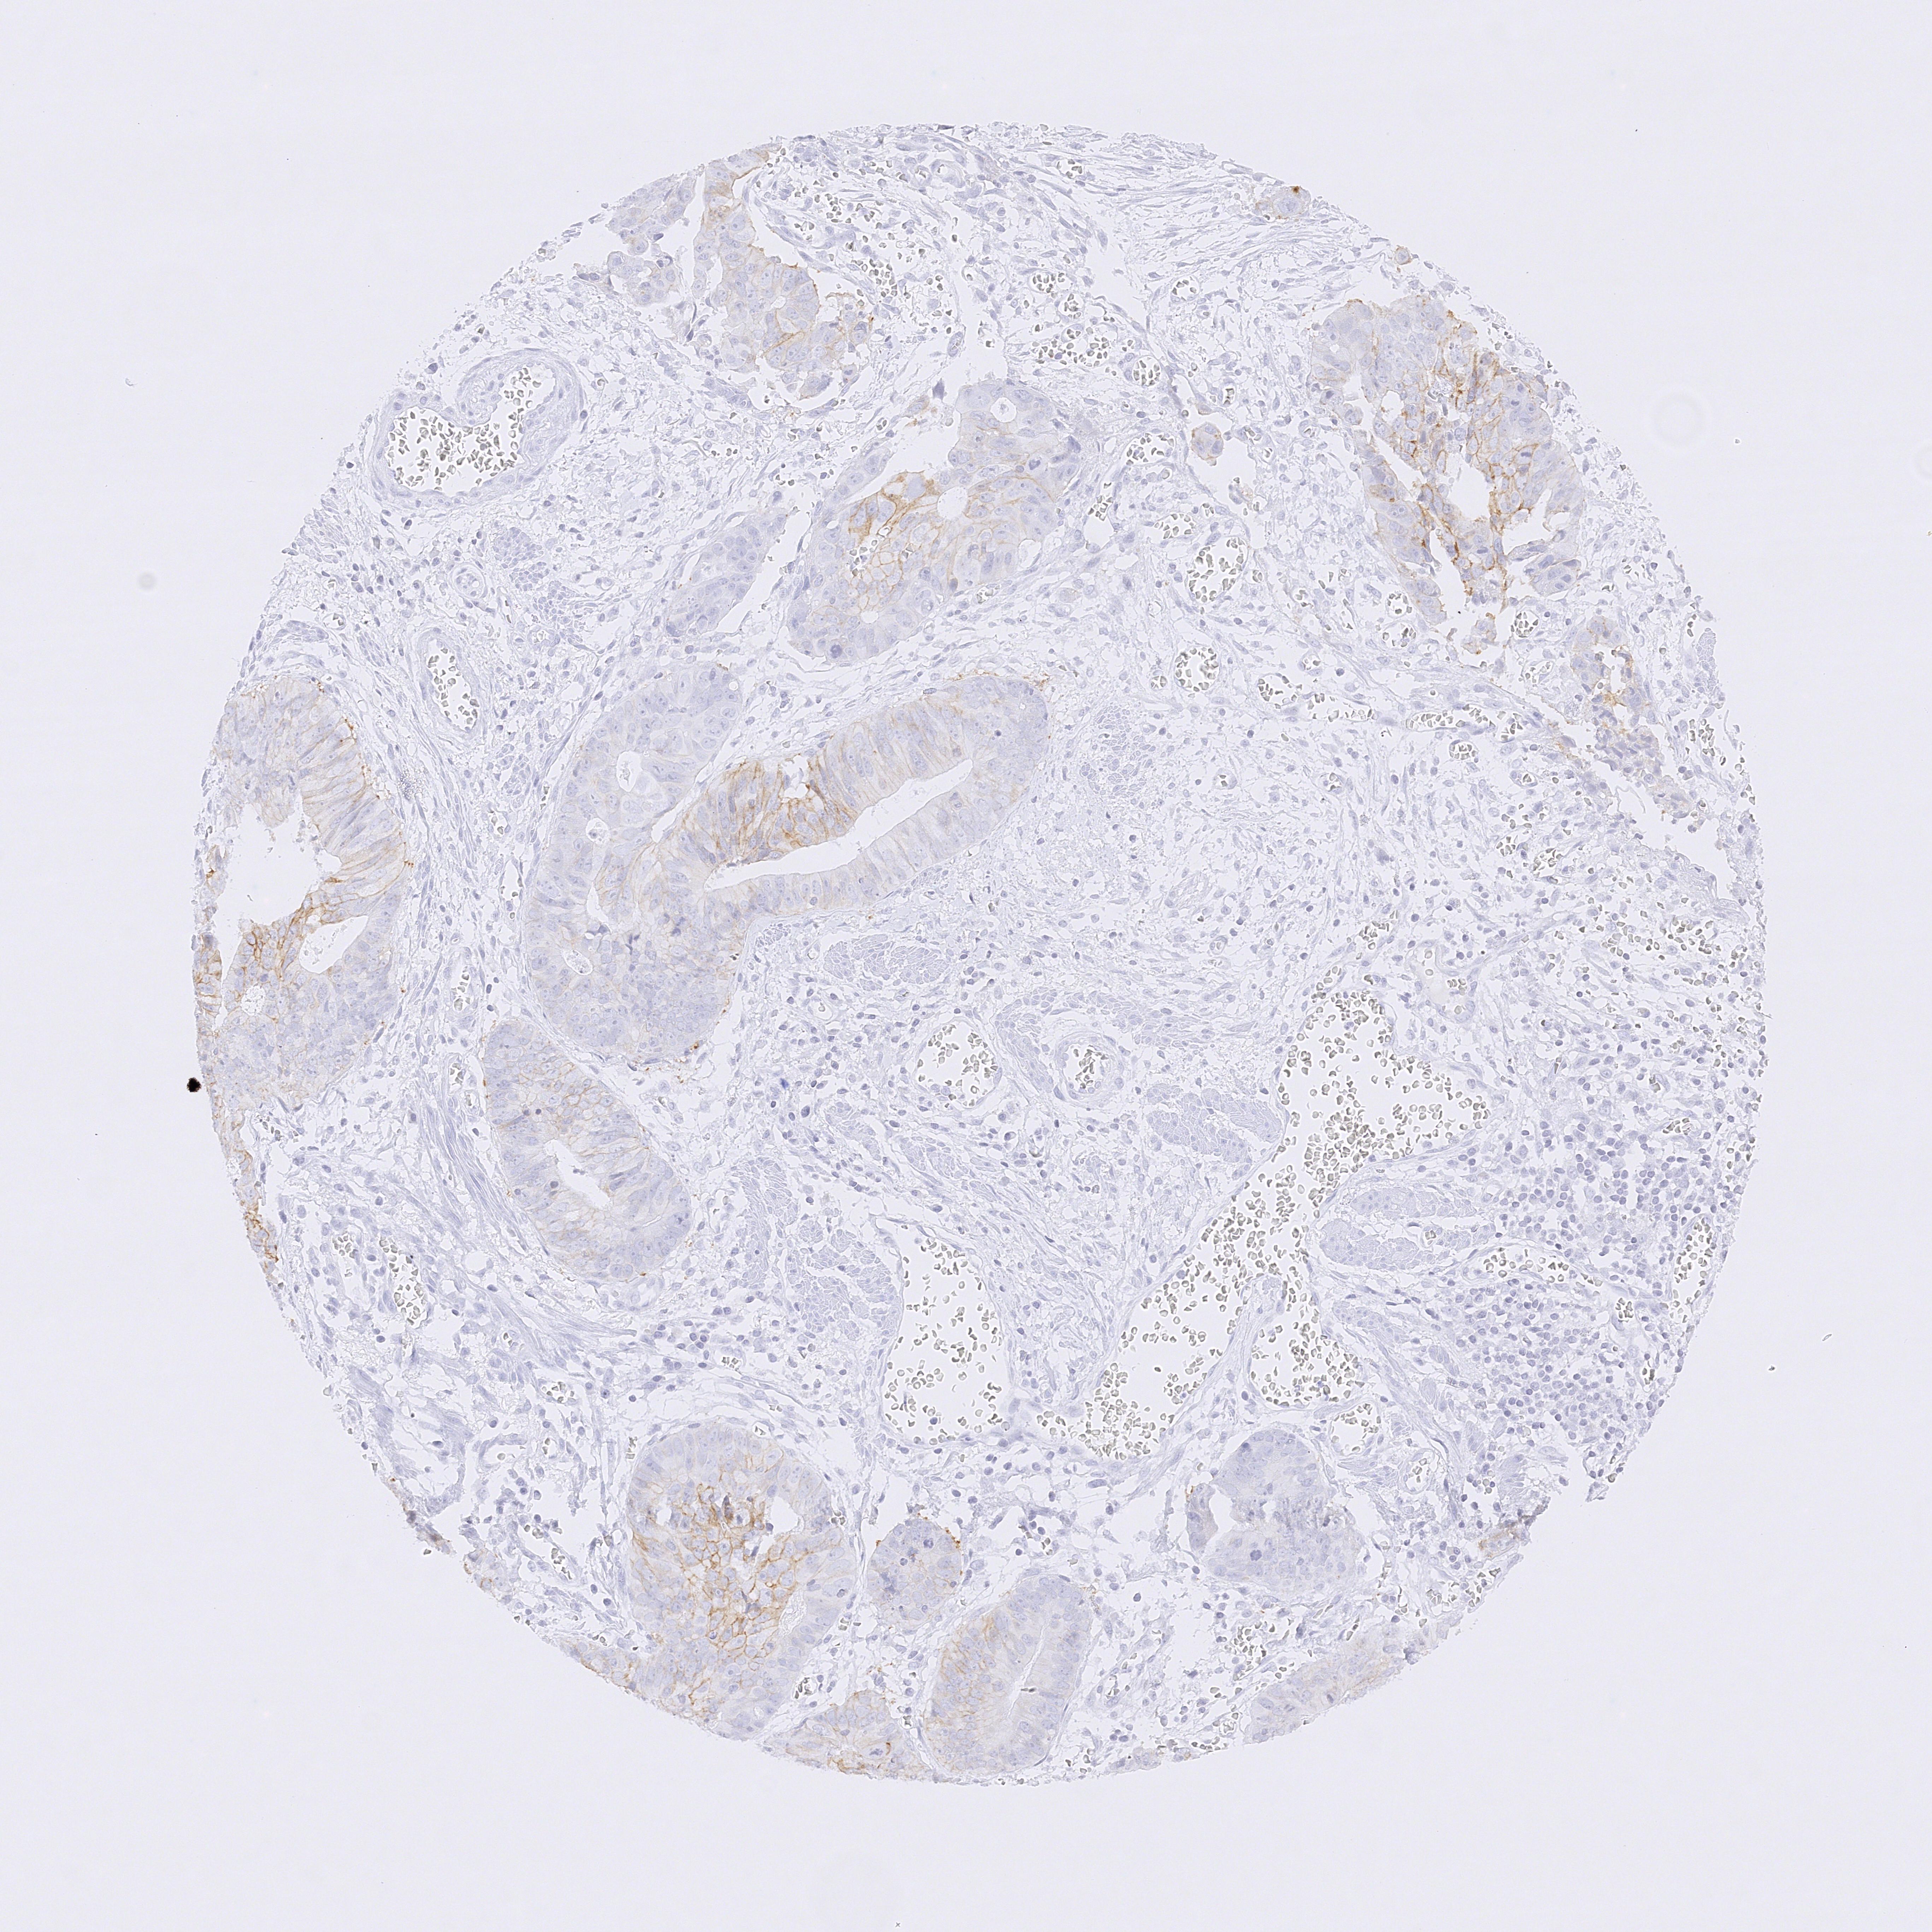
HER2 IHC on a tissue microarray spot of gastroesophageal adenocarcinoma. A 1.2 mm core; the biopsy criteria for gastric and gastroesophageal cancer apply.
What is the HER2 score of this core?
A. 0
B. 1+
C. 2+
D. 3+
C. 2+
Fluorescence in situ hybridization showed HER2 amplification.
The final HER2 status is positive.